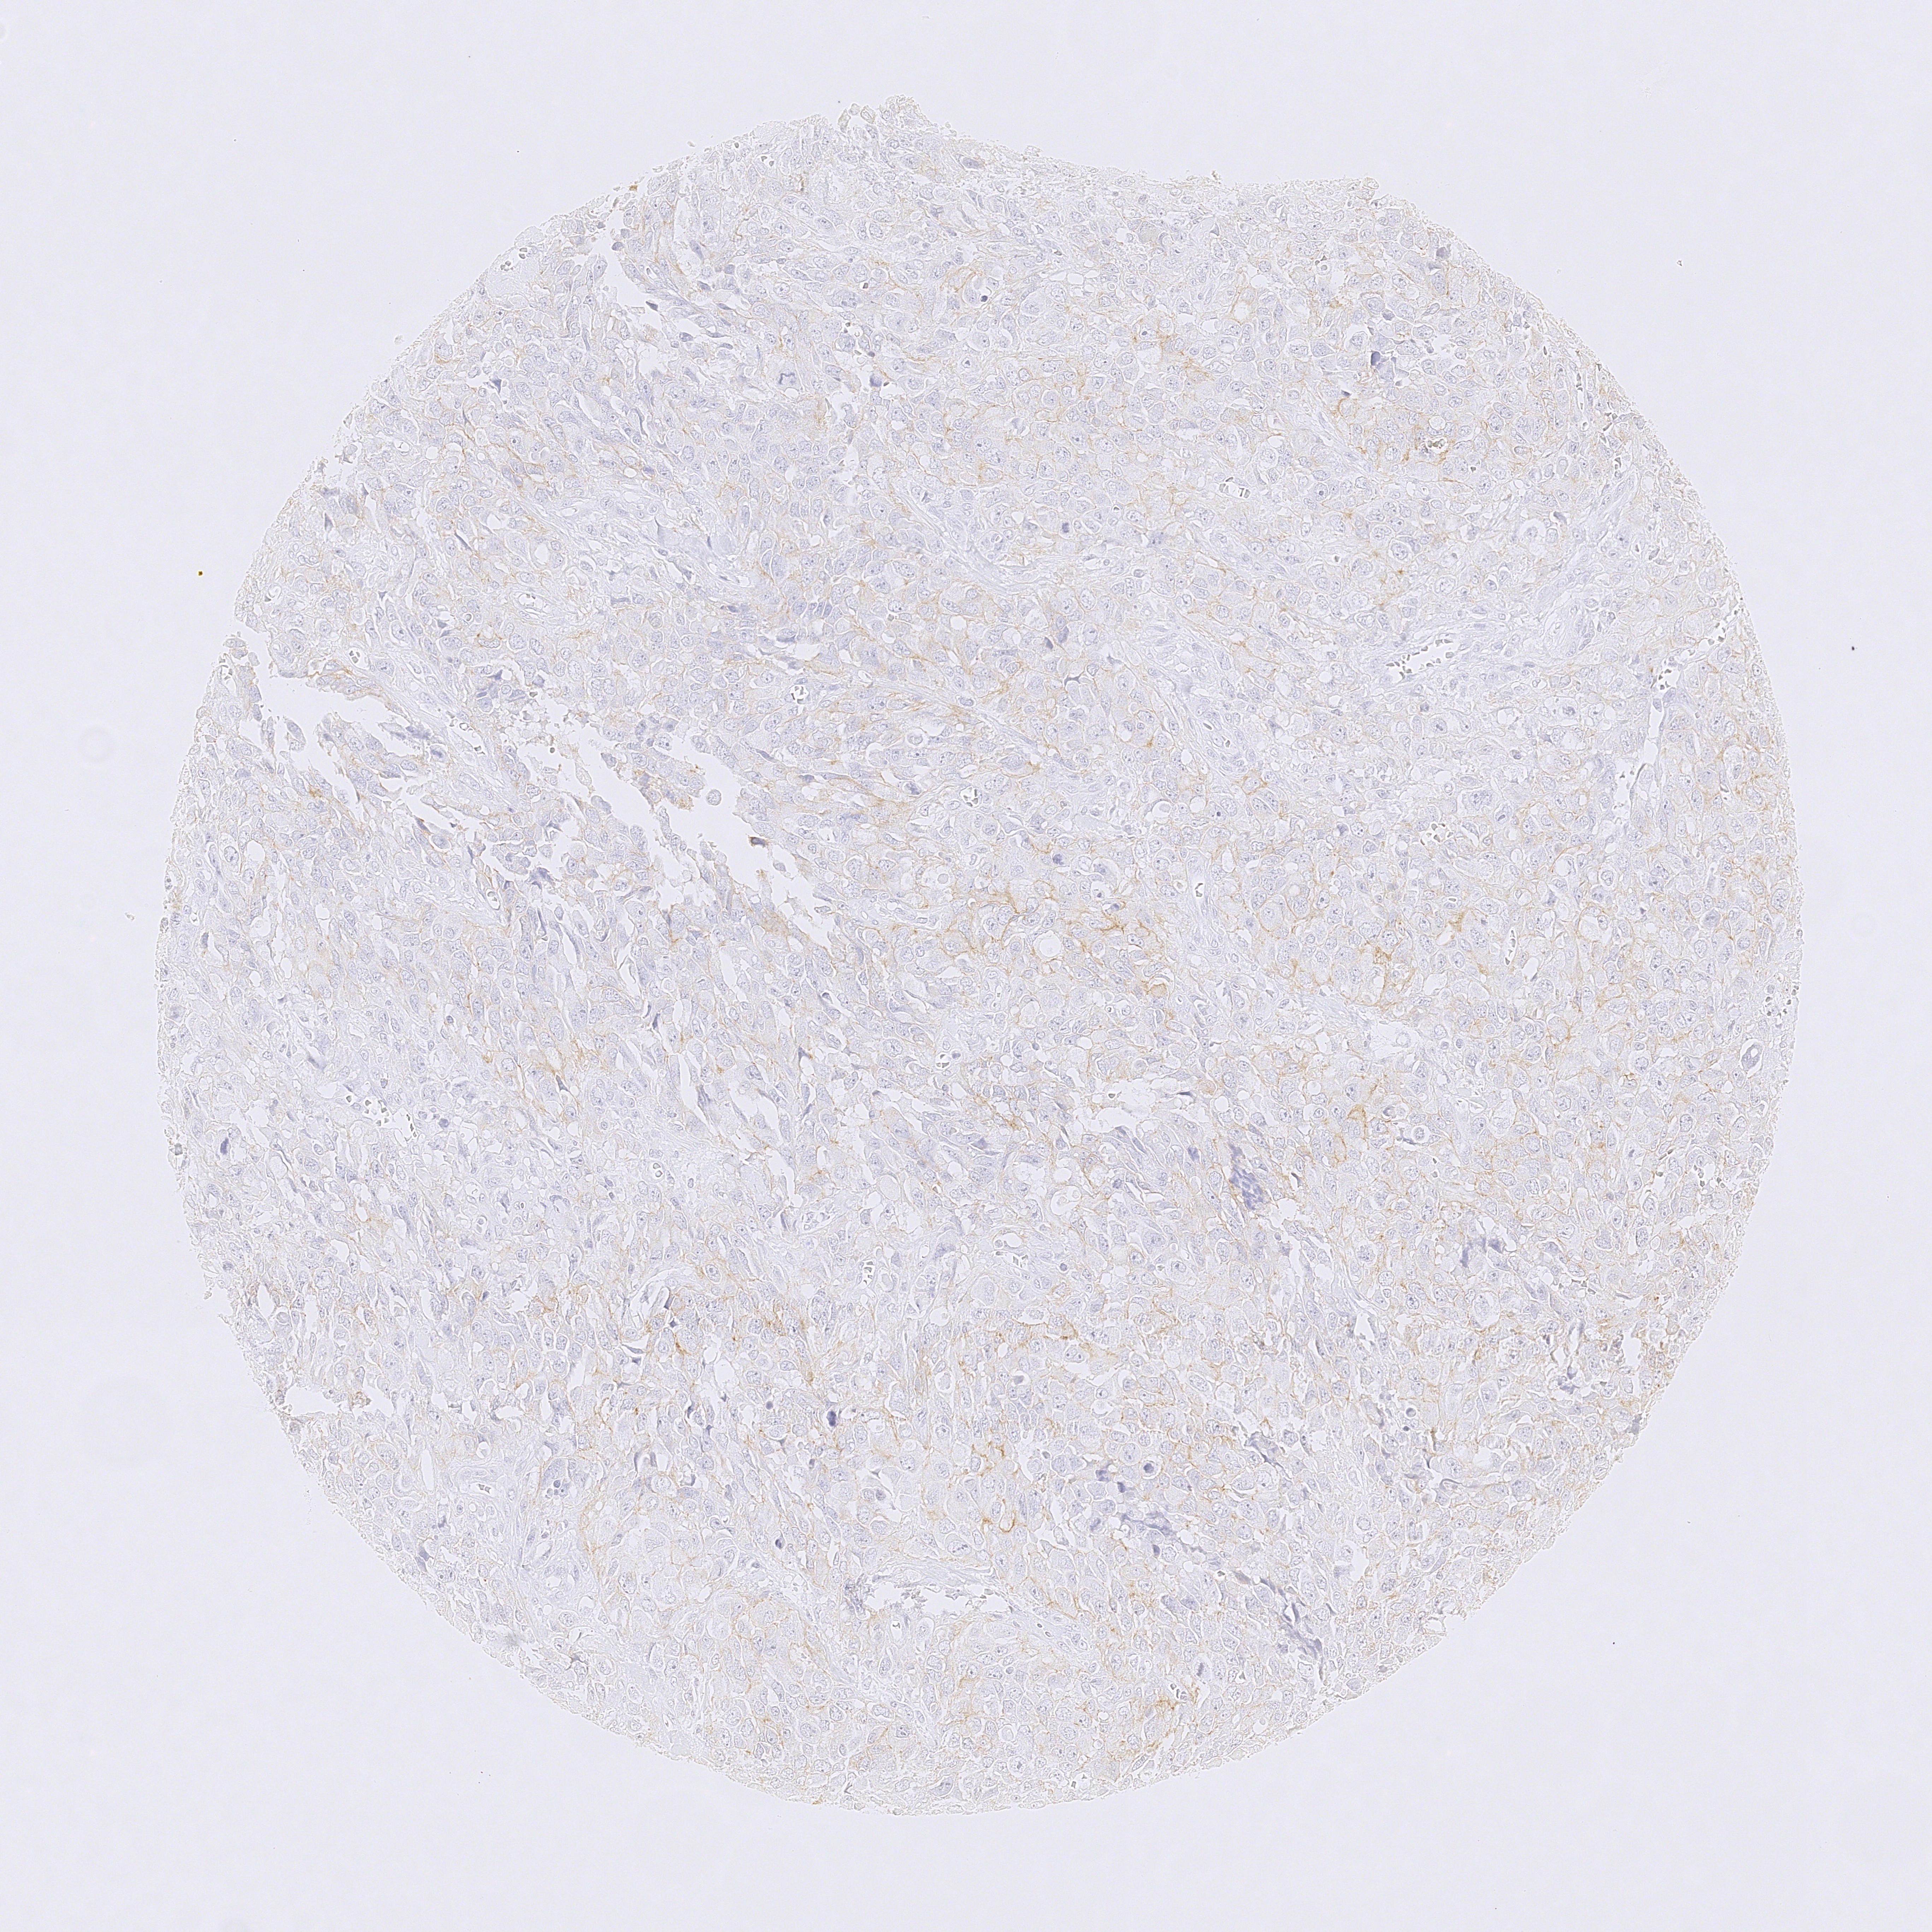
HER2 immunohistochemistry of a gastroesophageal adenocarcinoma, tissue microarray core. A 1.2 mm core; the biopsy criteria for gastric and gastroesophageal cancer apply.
IHC score: 0
Interpretation: negative